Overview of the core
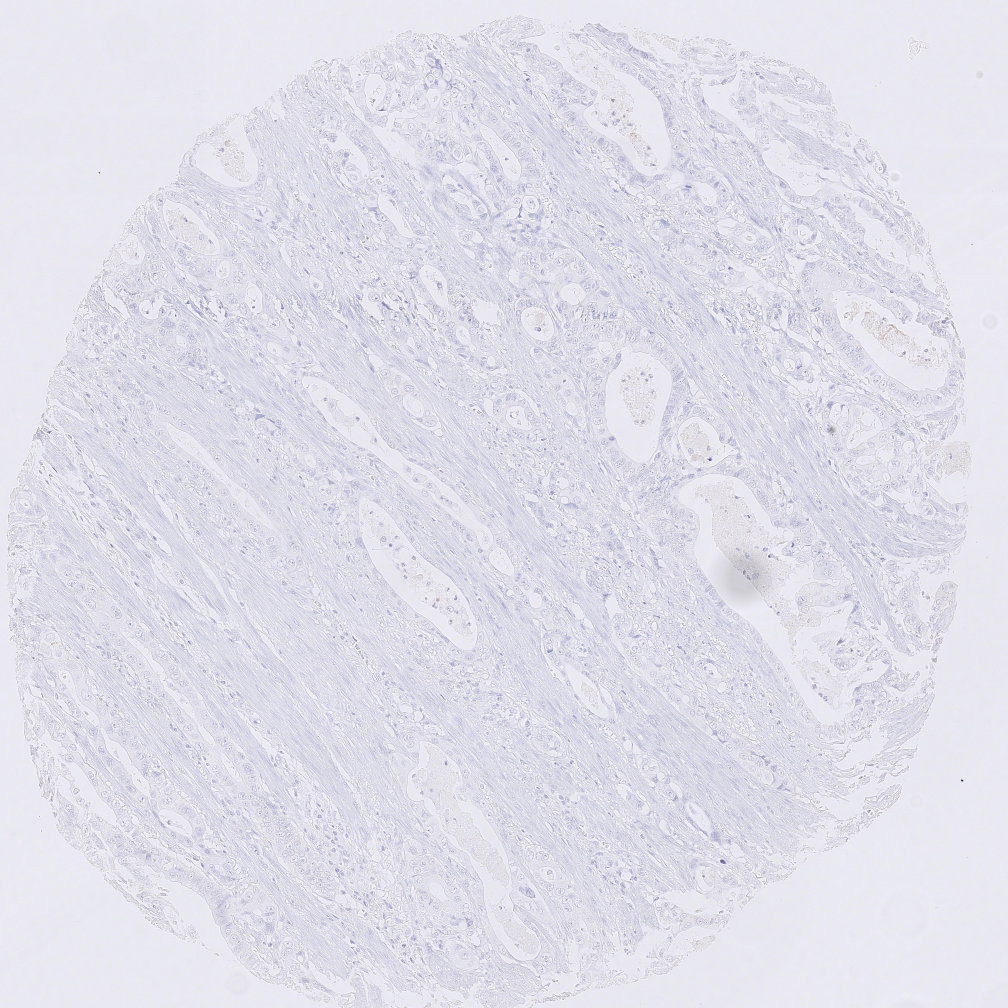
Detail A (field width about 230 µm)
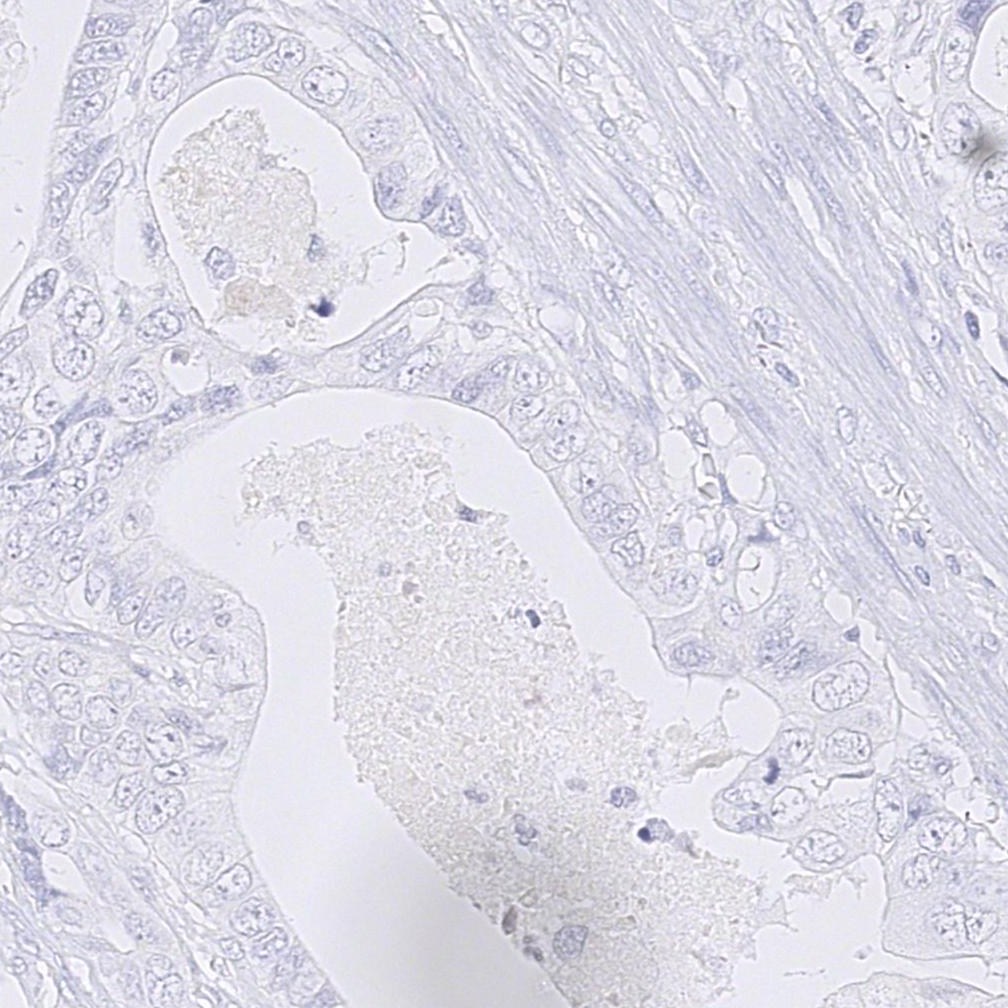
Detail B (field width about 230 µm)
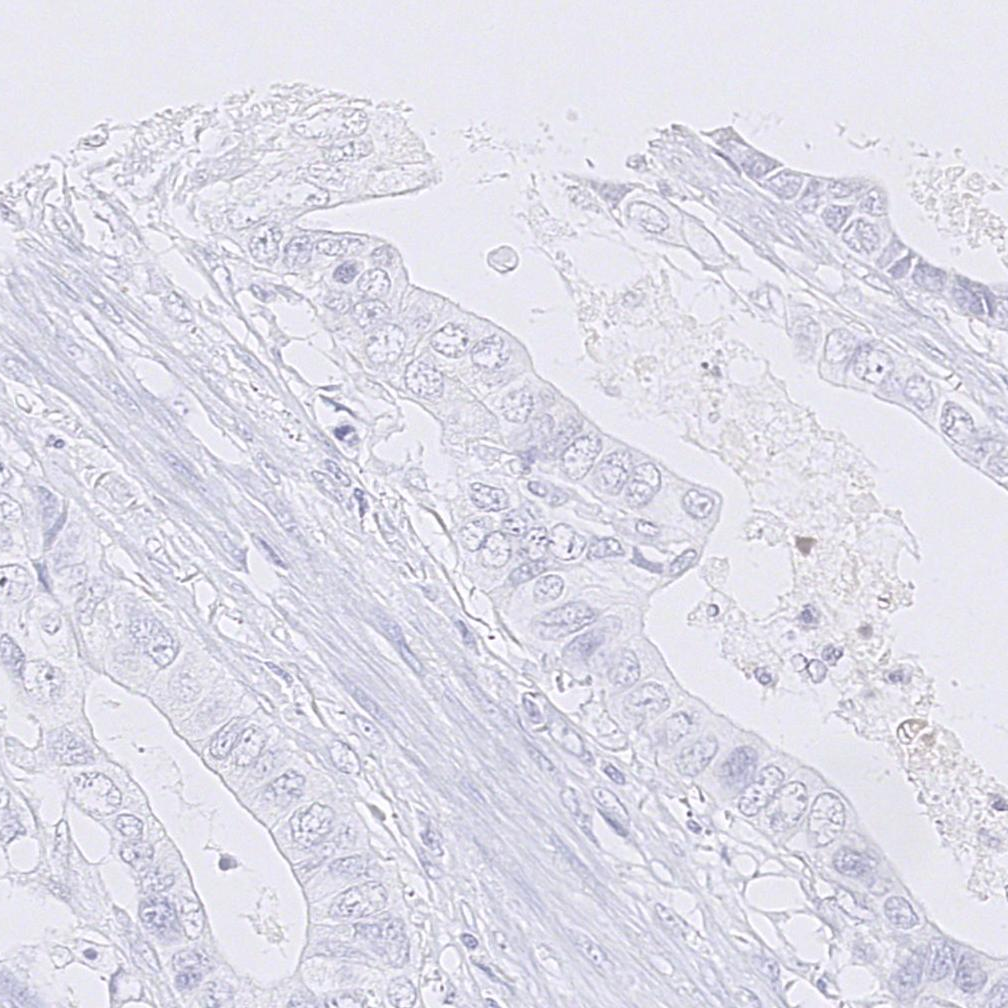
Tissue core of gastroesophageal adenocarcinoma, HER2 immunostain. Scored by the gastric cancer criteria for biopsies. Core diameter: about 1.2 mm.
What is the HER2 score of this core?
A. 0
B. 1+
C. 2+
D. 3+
A. 0